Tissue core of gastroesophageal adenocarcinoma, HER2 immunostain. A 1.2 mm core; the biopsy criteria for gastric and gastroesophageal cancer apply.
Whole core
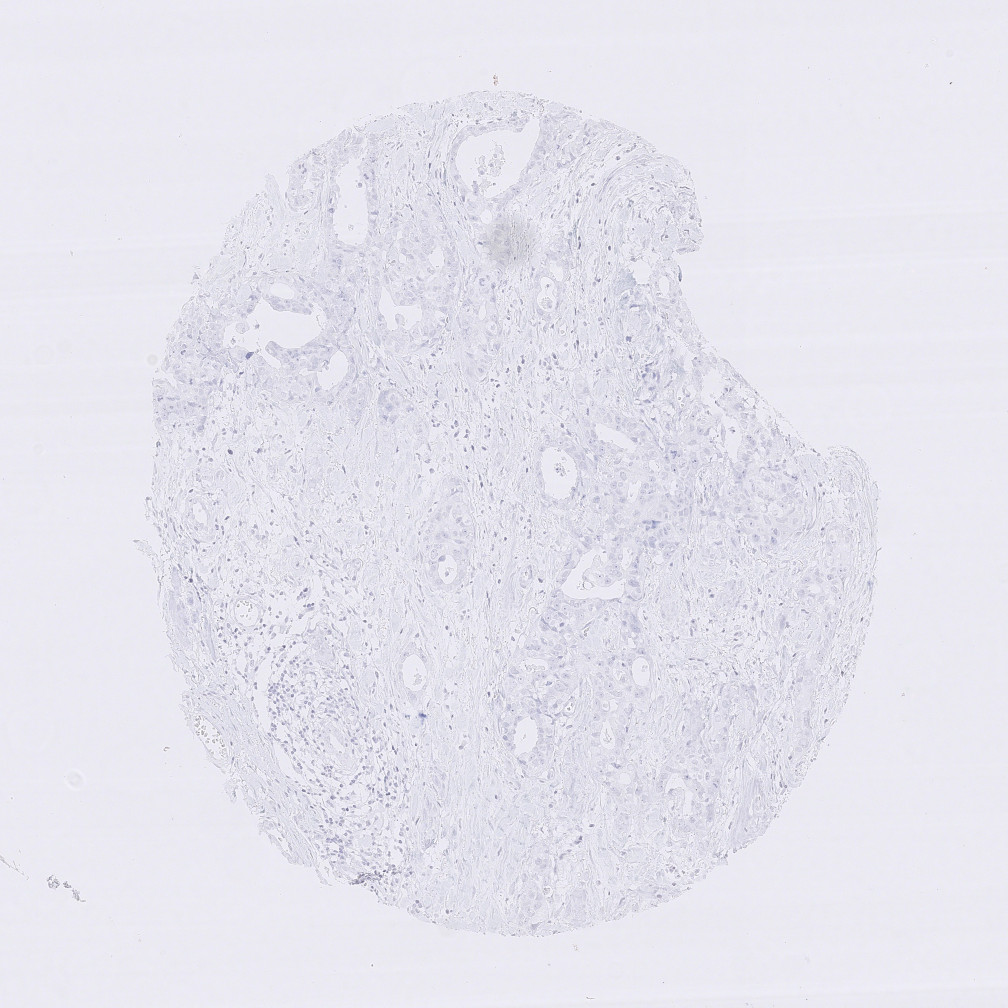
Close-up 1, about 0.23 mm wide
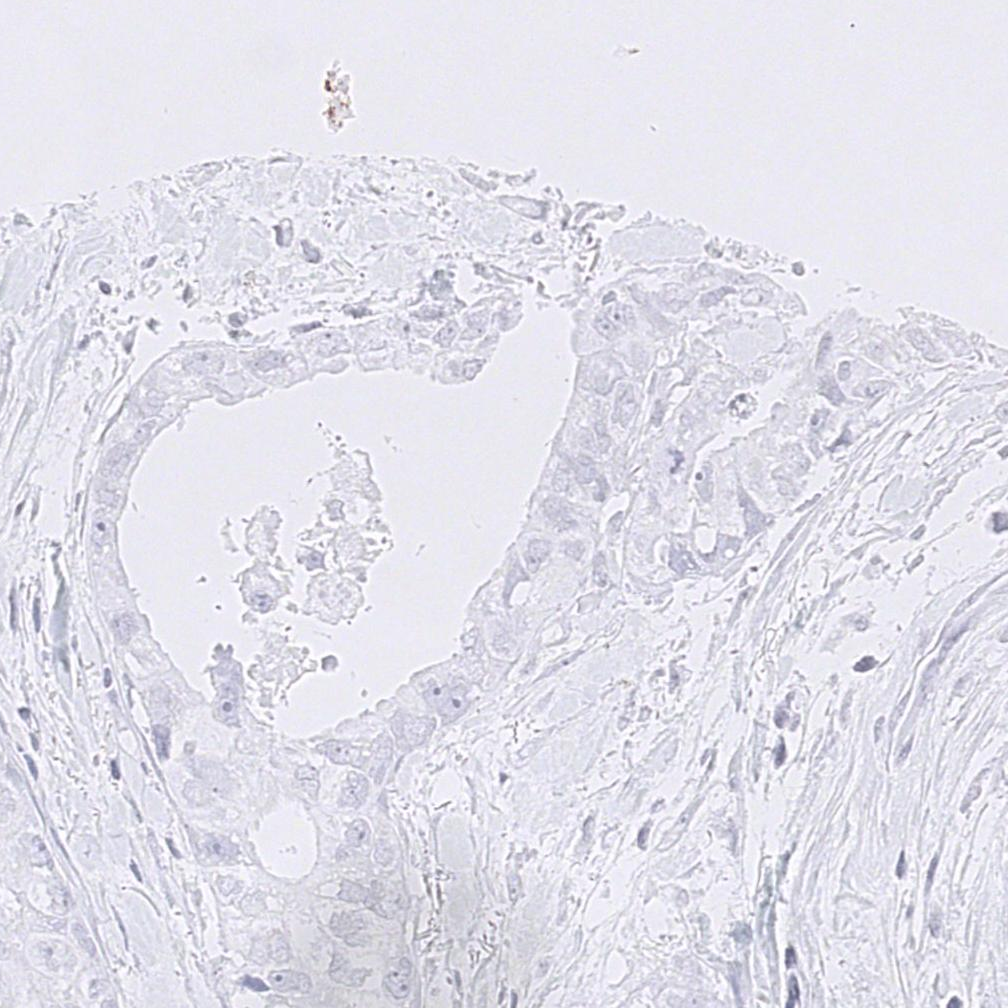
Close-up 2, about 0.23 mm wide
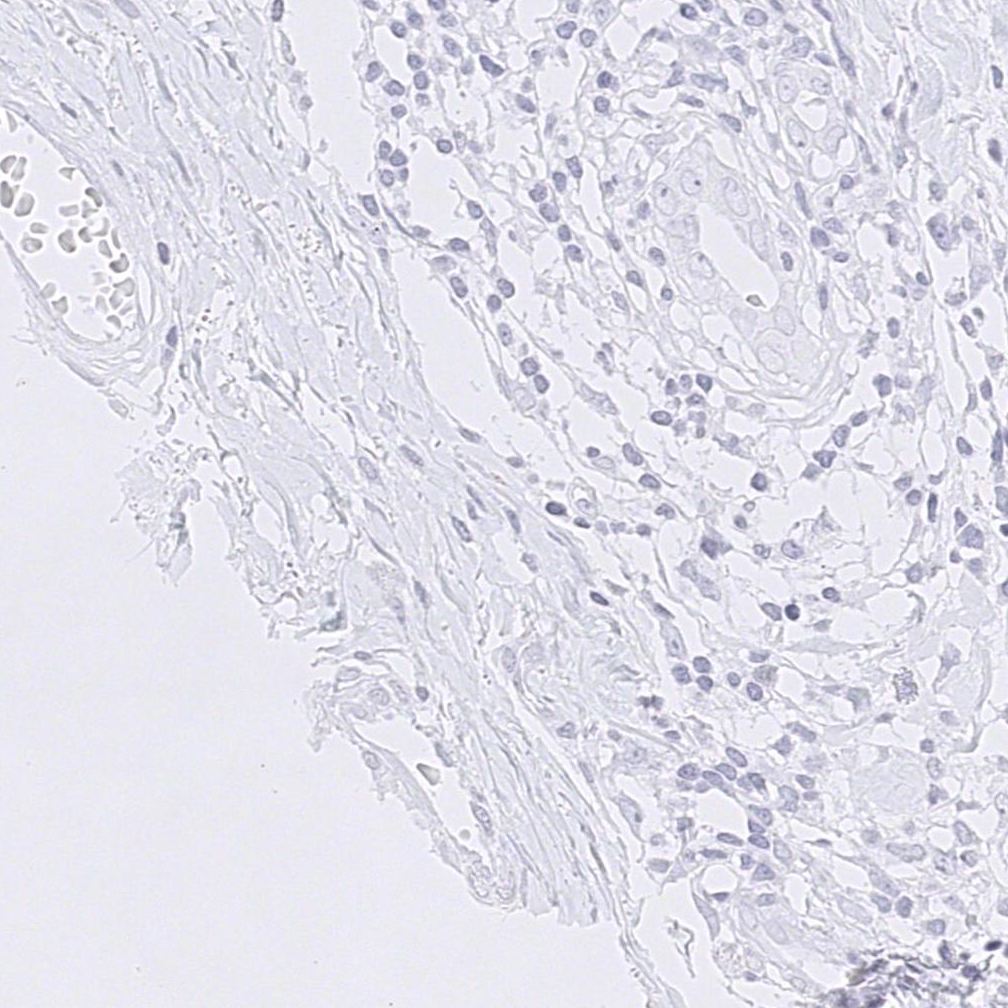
IHC score 0, negative.